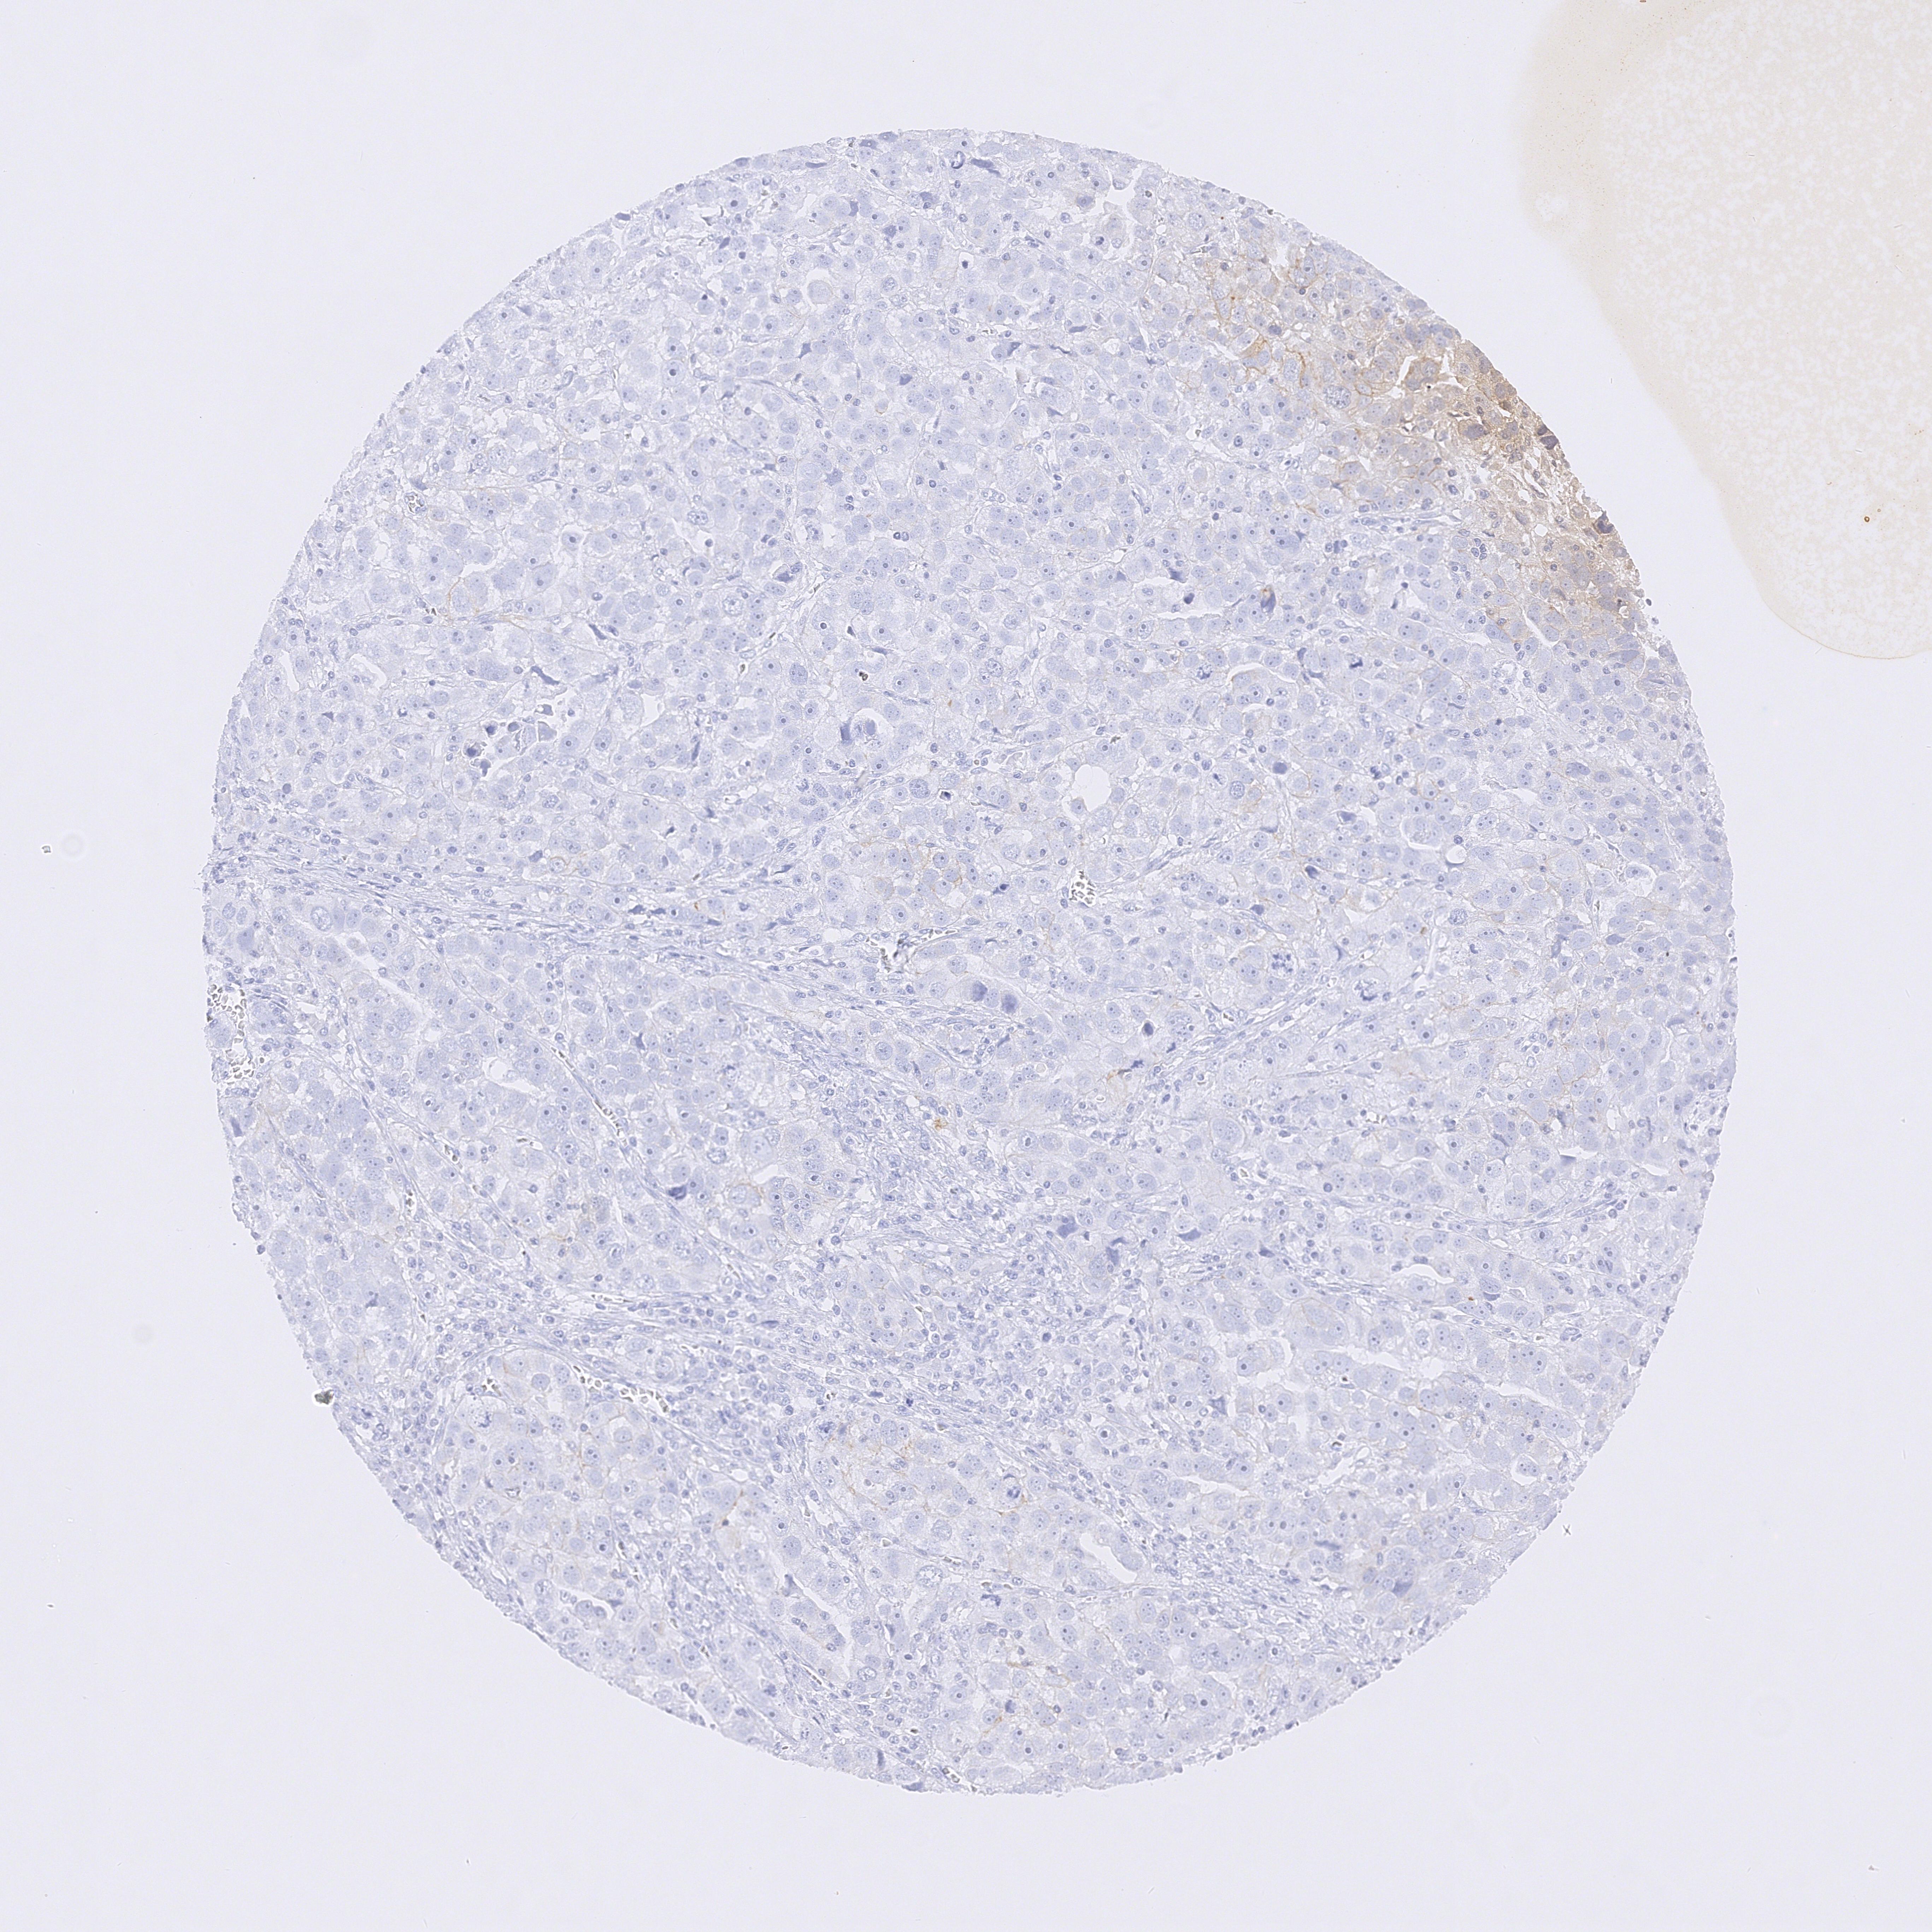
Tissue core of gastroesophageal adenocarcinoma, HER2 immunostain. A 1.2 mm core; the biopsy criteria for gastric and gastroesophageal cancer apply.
HER2 score: 0
Interpretation: negative